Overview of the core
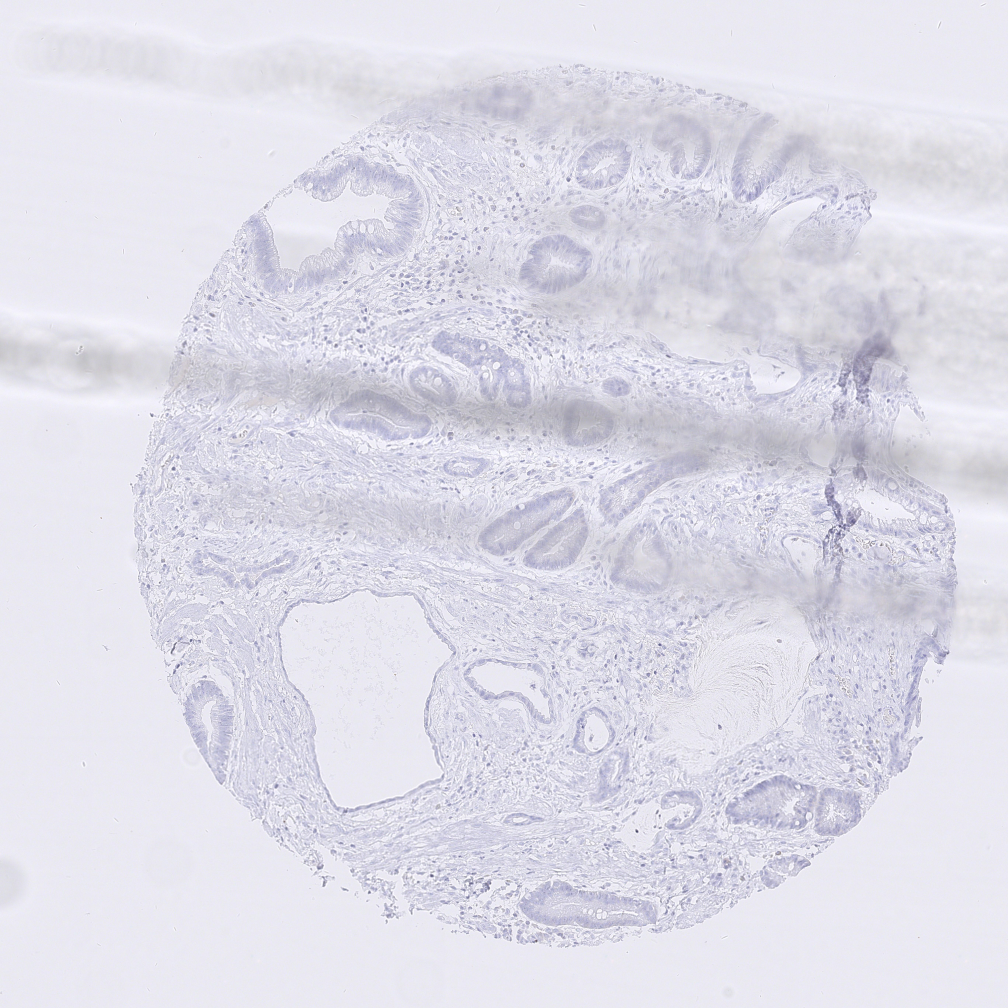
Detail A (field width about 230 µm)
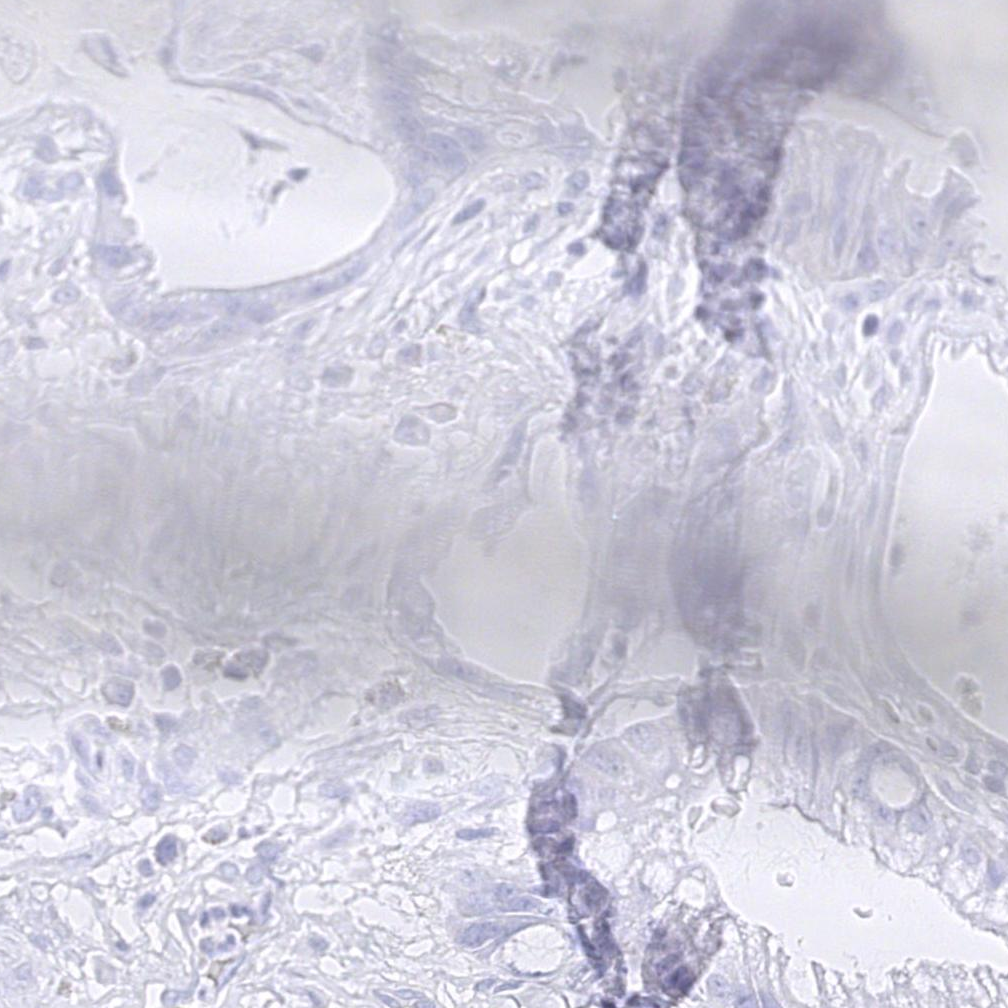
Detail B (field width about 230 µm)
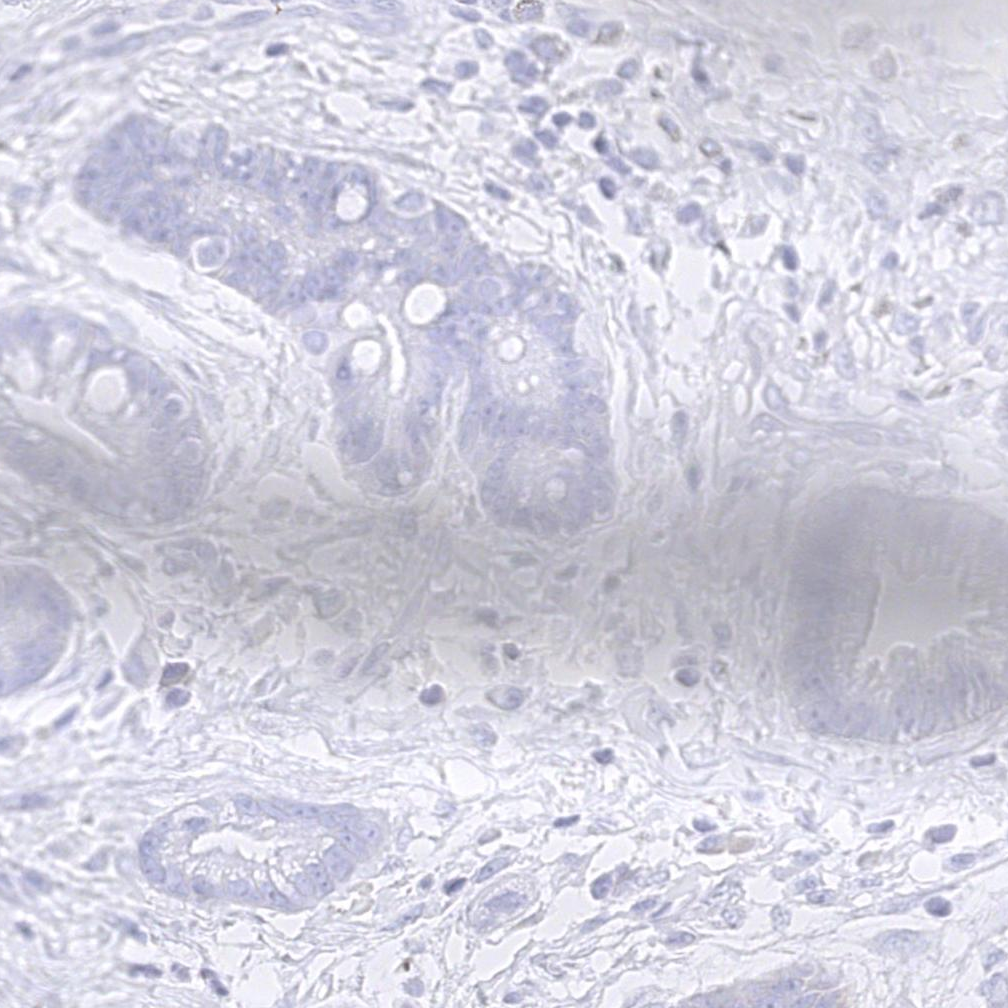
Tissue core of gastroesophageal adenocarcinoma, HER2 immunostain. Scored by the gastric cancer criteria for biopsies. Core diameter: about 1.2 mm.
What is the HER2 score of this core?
Negative for HER2 by immunohistochemistry (score 0).